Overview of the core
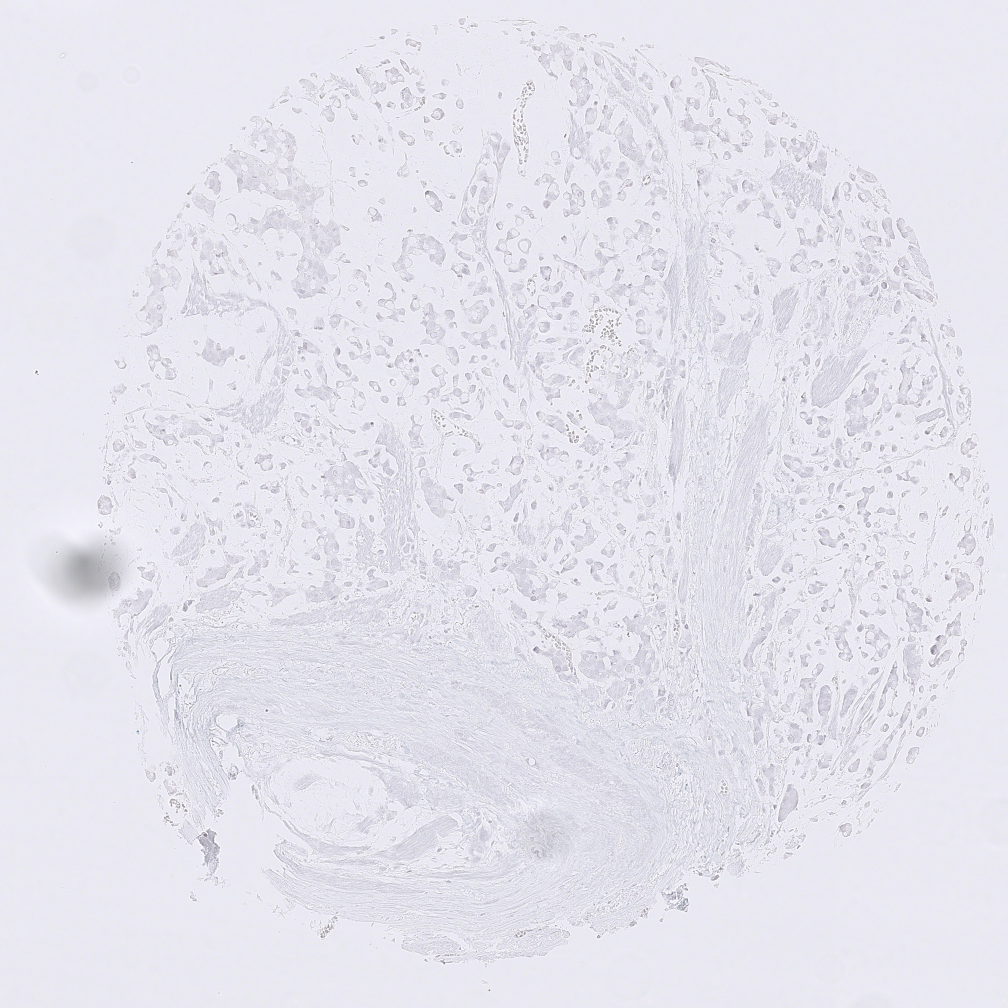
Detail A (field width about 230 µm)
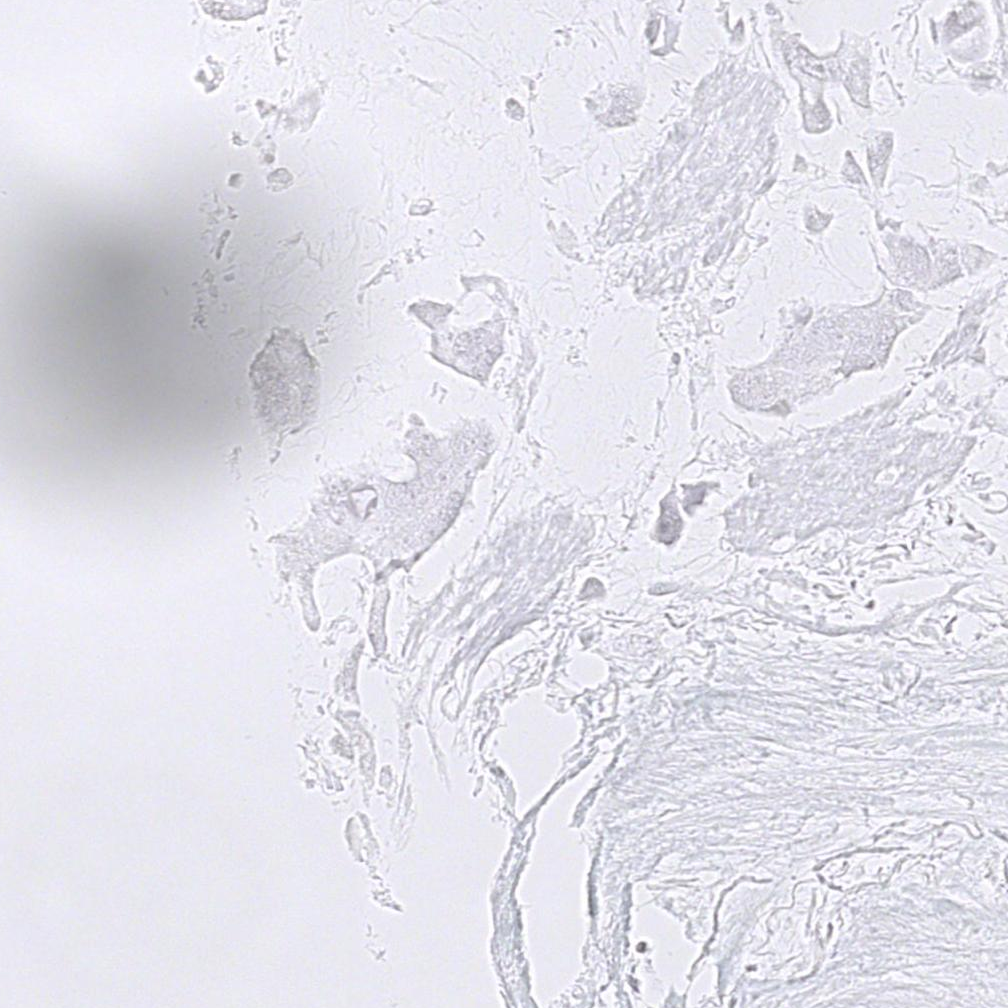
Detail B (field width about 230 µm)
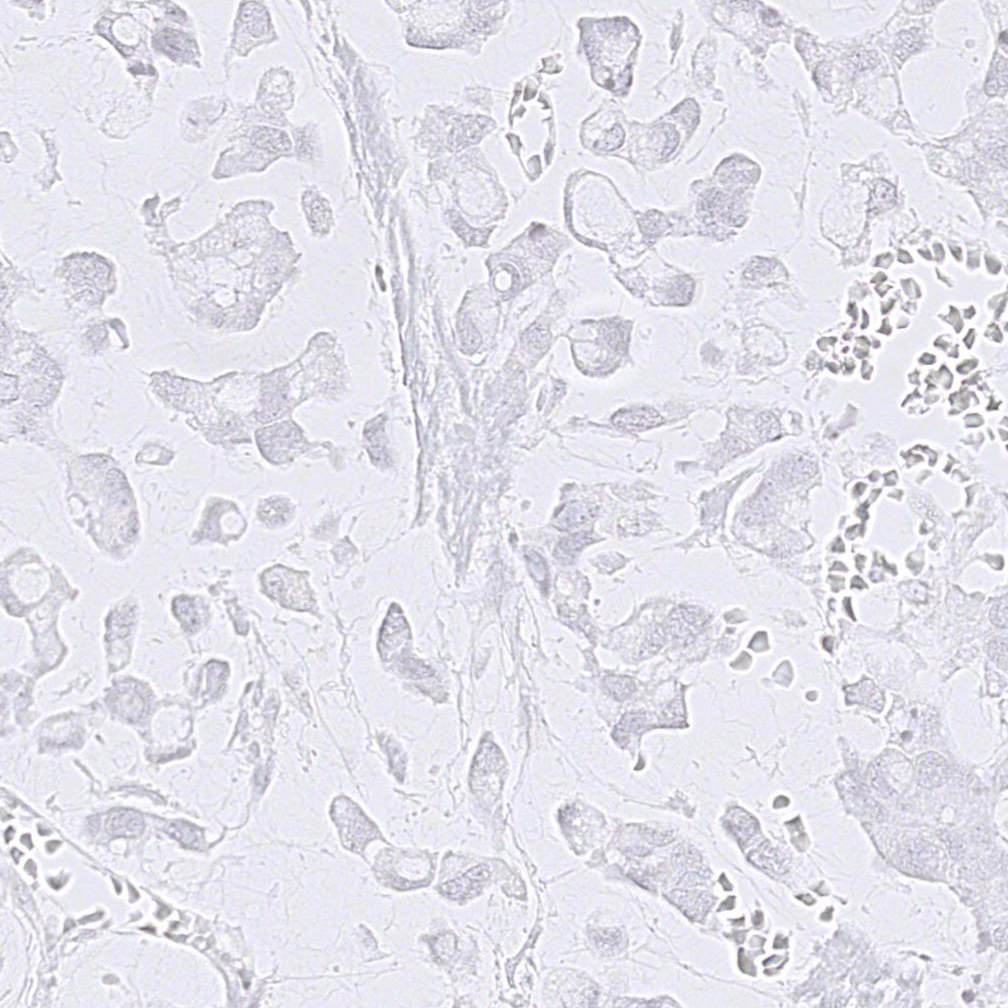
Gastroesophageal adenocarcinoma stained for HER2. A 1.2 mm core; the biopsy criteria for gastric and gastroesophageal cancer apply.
Negative for HER2 by immunohistochemistry (score 0).